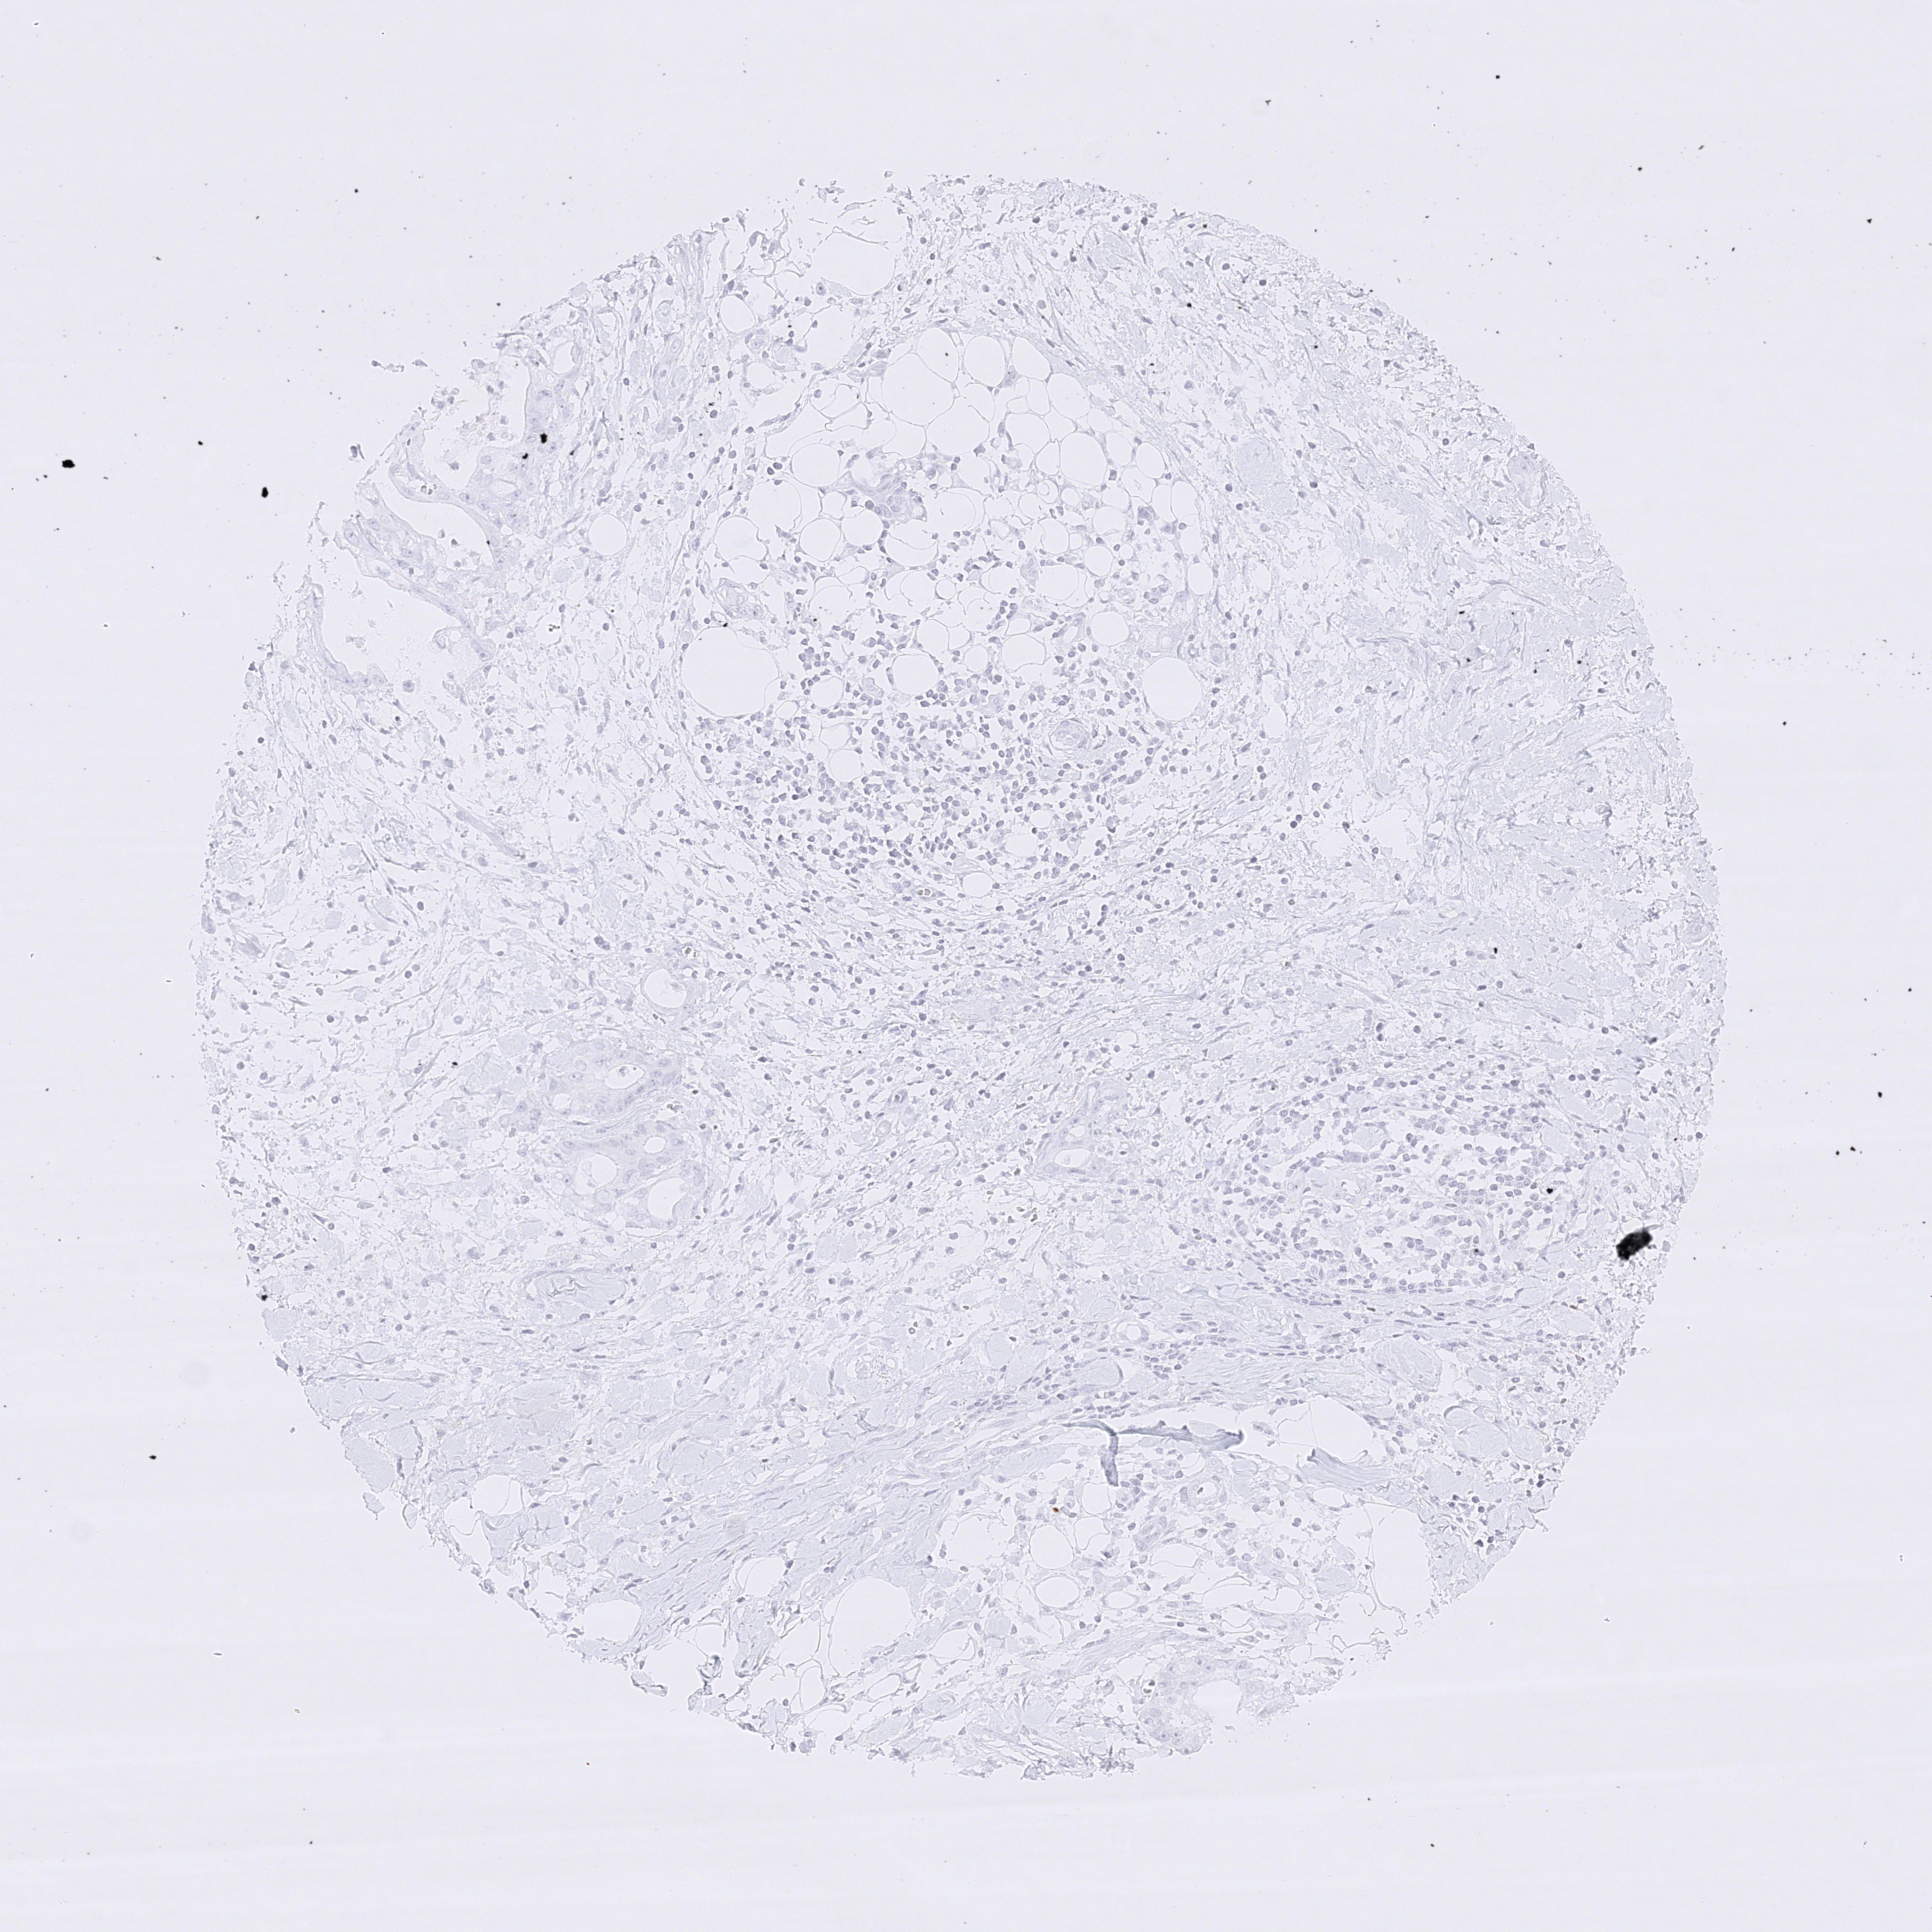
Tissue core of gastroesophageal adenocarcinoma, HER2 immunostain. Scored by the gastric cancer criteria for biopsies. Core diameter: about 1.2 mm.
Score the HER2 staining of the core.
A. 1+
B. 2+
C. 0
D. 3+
C. 0